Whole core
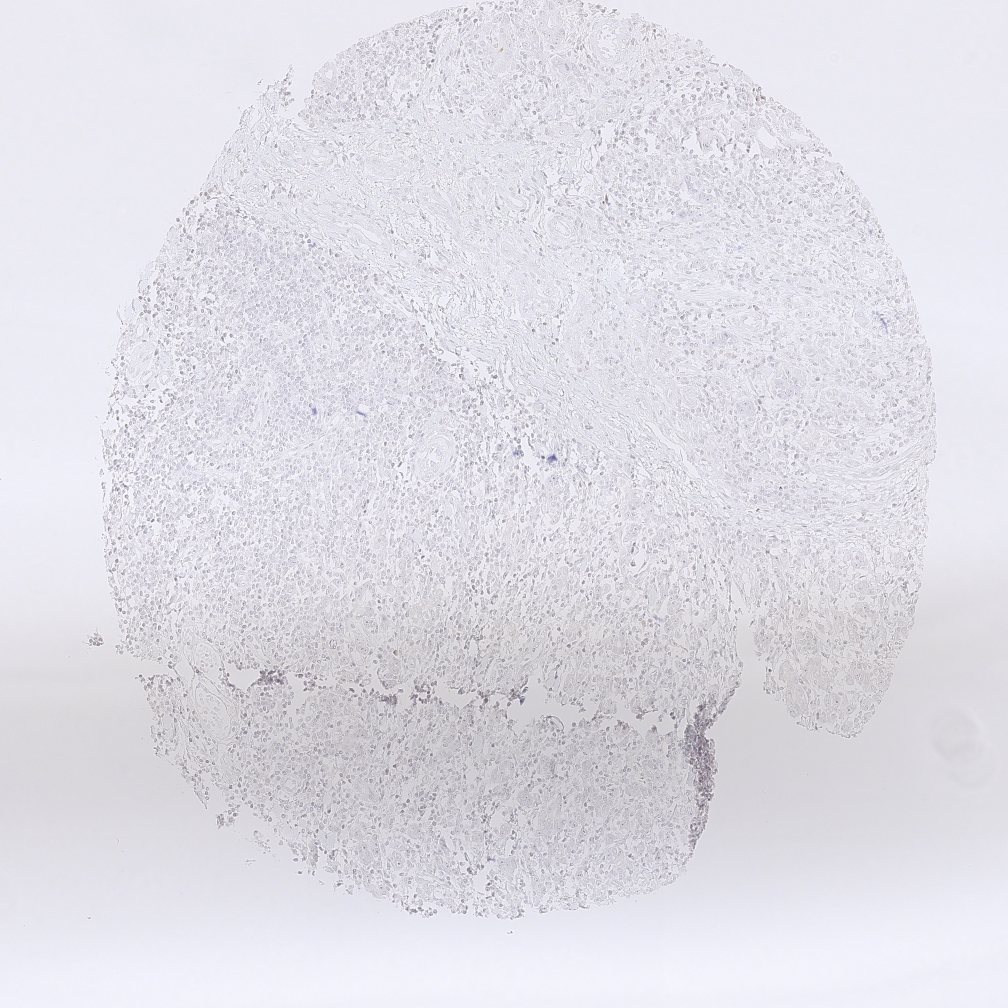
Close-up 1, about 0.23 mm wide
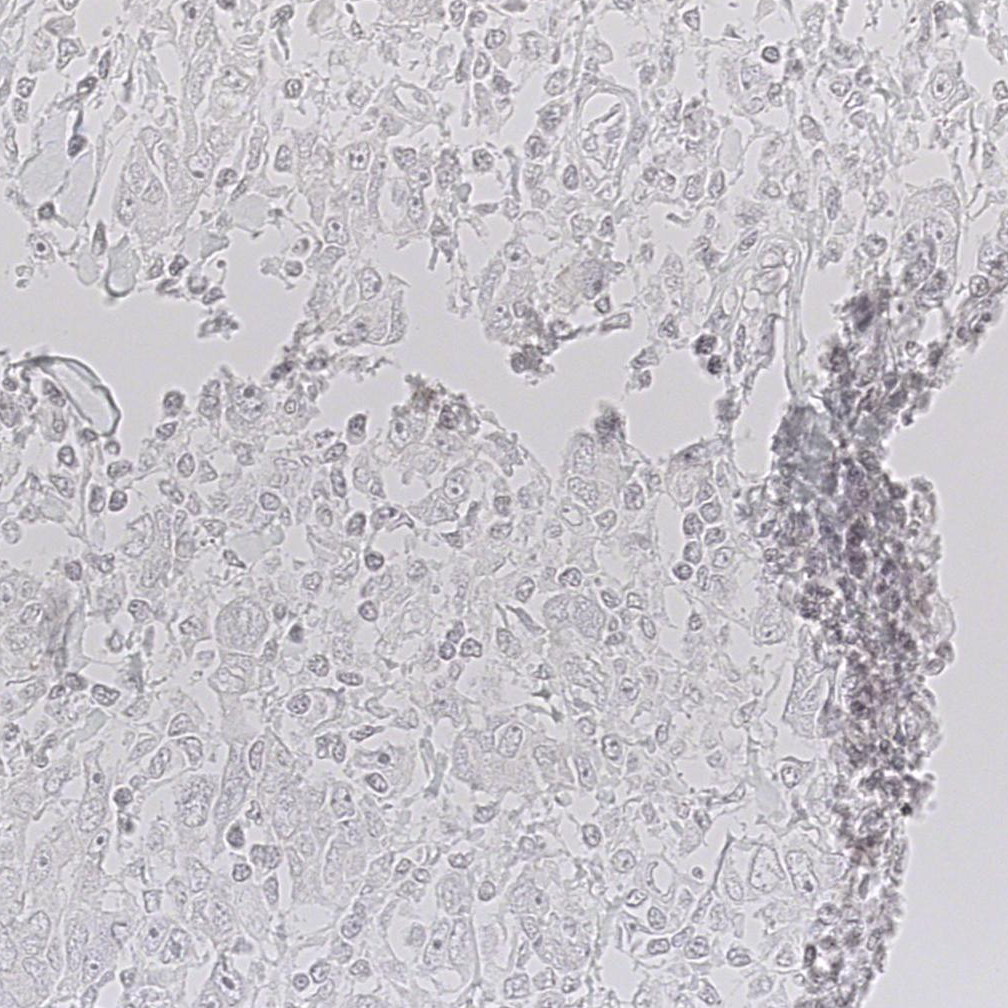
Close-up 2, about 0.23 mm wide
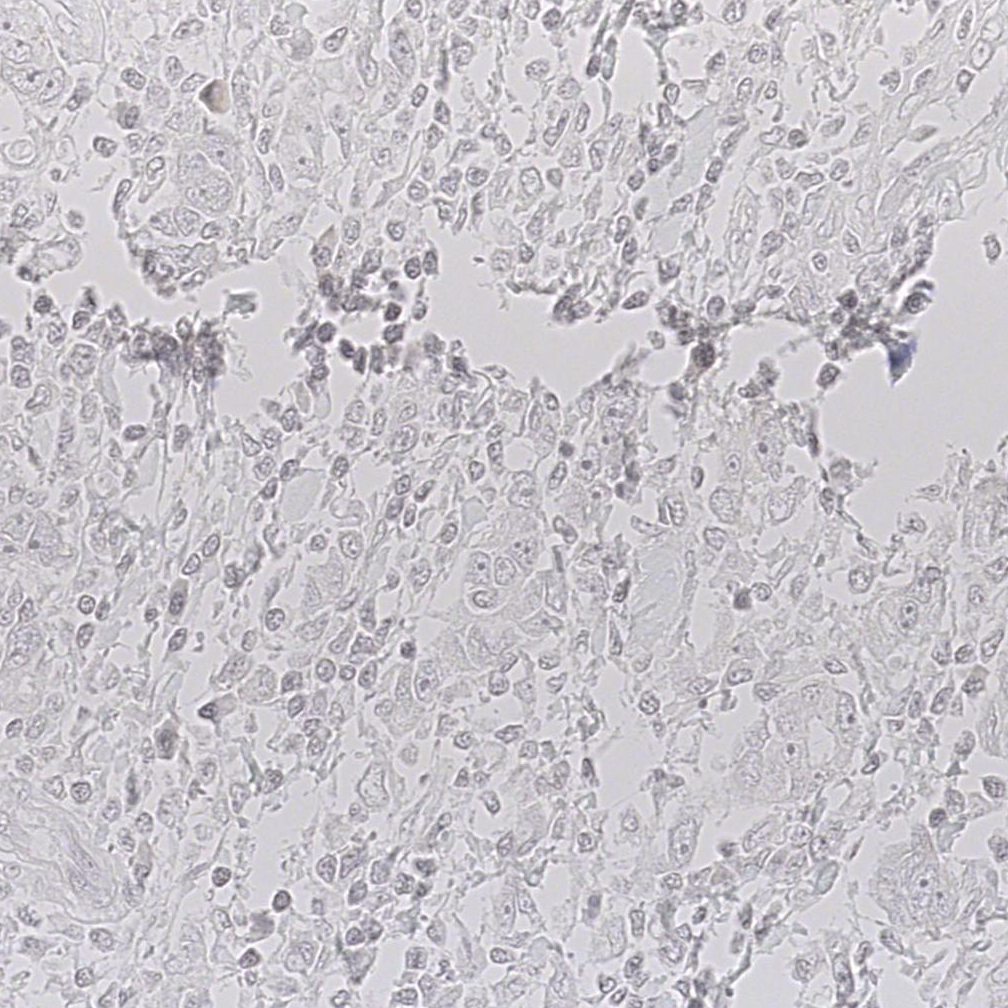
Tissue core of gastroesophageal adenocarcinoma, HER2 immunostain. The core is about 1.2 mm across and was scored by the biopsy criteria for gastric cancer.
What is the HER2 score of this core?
Negative for HER2 by immunohistochemistry (score 0).